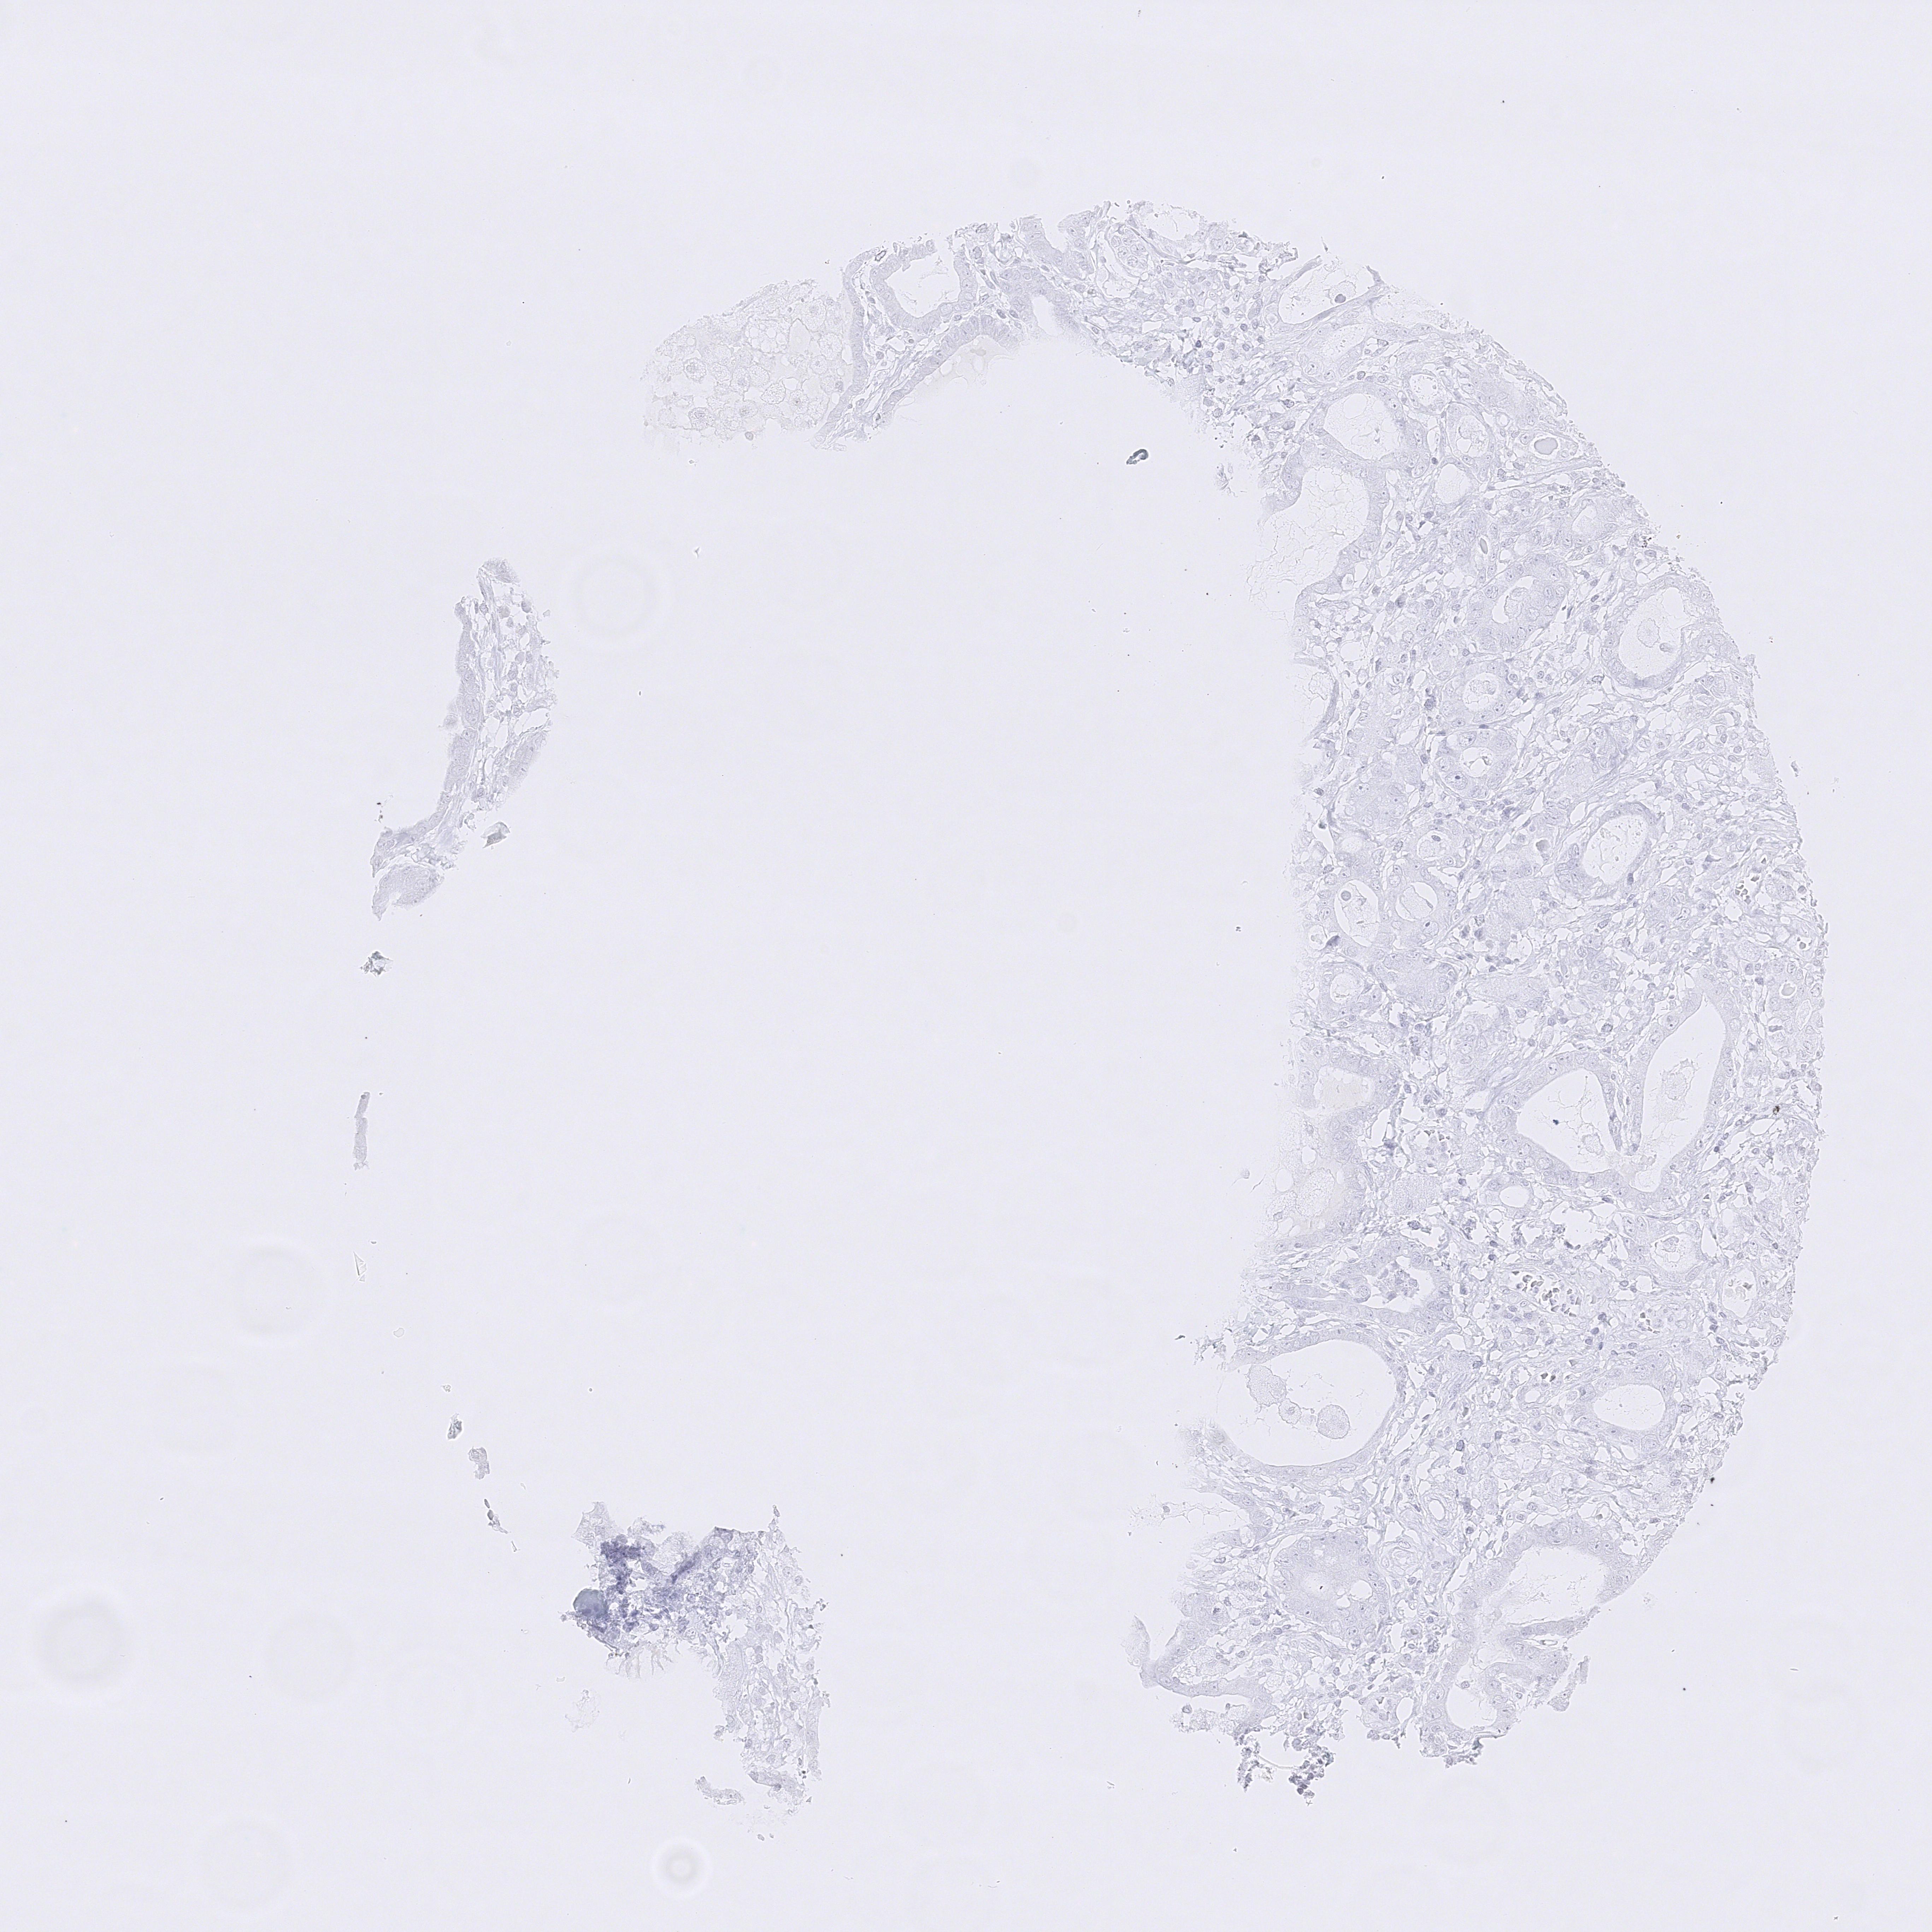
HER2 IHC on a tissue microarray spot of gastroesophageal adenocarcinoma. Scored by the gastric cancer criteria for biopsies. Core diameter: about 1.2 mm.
IHC score: 0
Interpretation: negative